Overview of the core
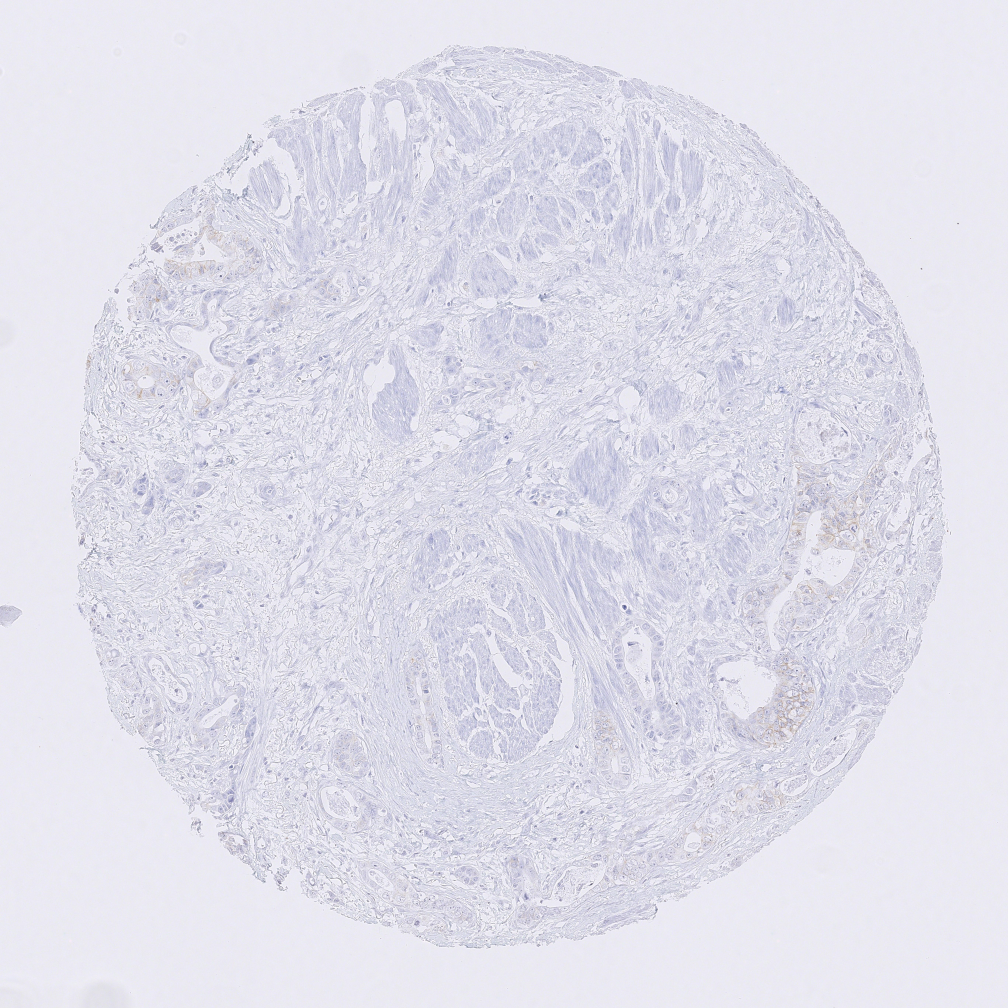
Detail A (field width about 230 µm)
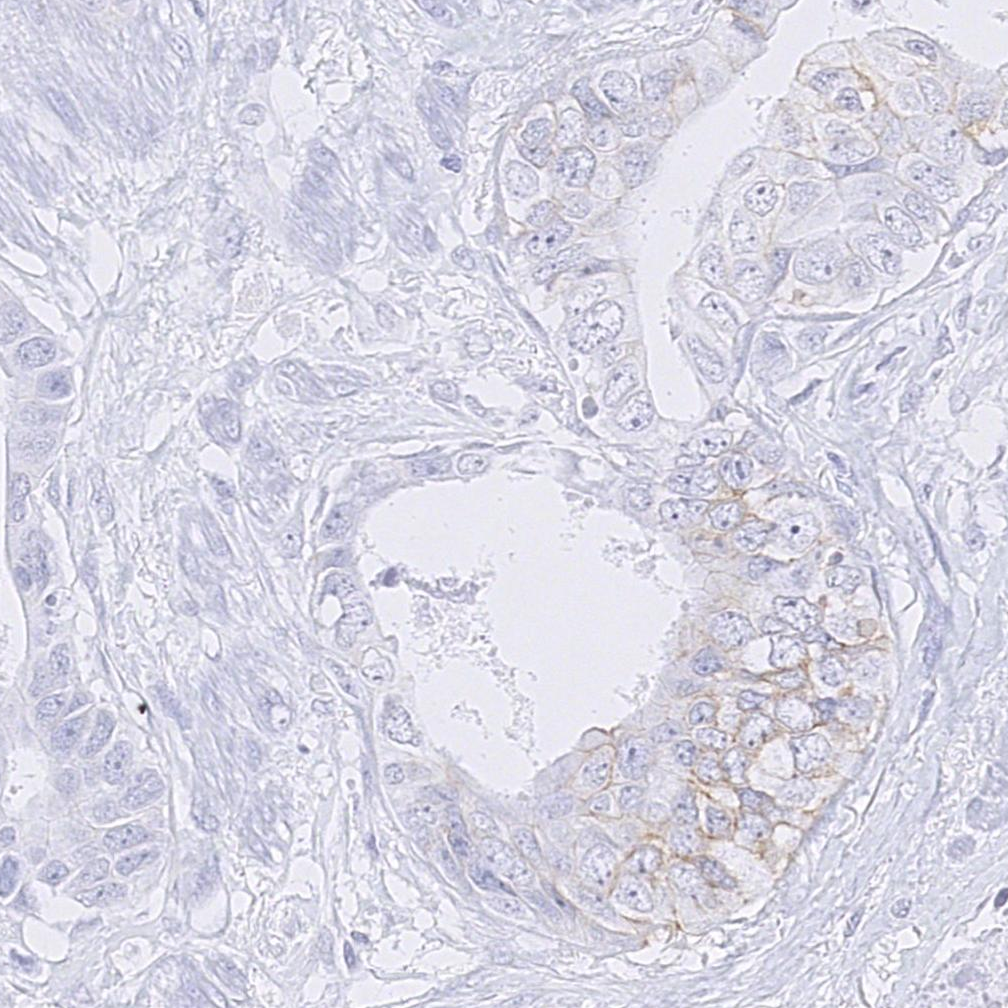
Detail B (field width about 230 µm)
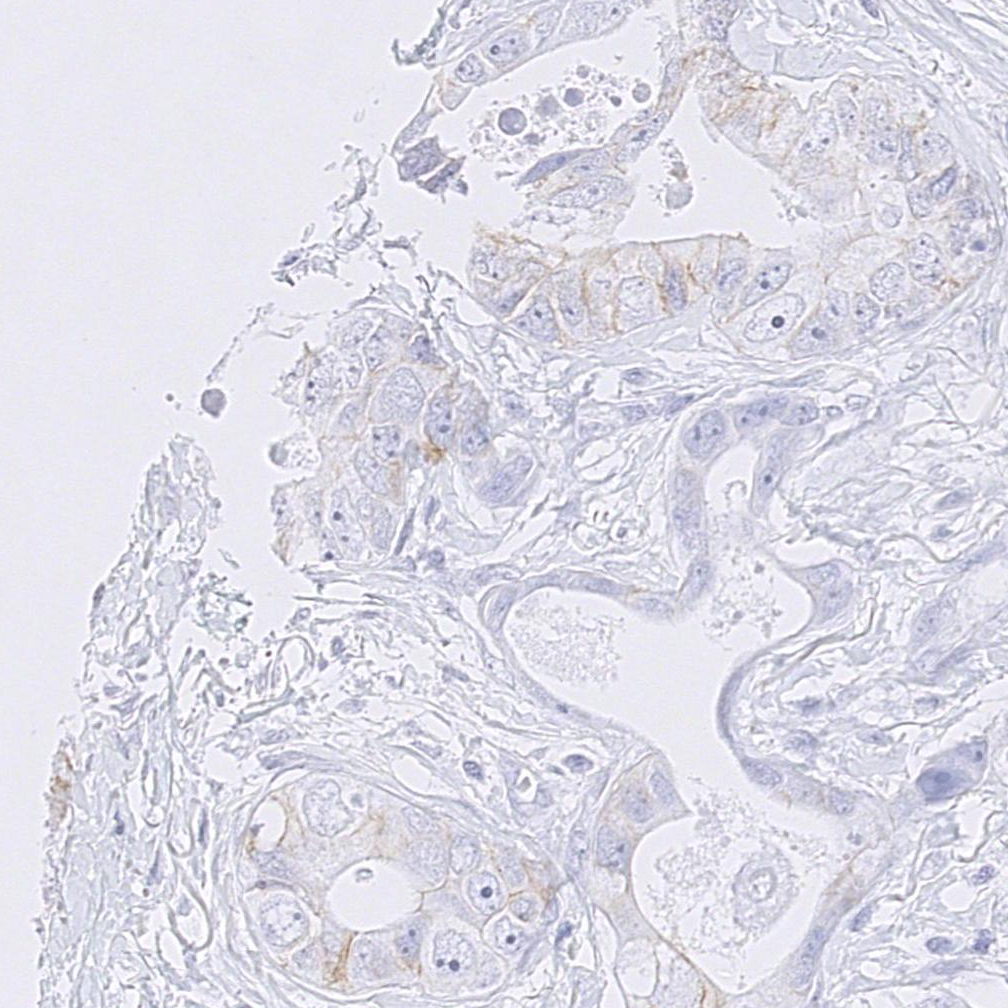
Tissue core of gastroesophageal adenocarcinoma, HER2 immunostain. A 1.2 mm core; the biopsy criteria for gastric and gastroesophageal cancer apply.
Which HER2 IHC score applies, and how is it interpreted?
HER2 score 0, negative.